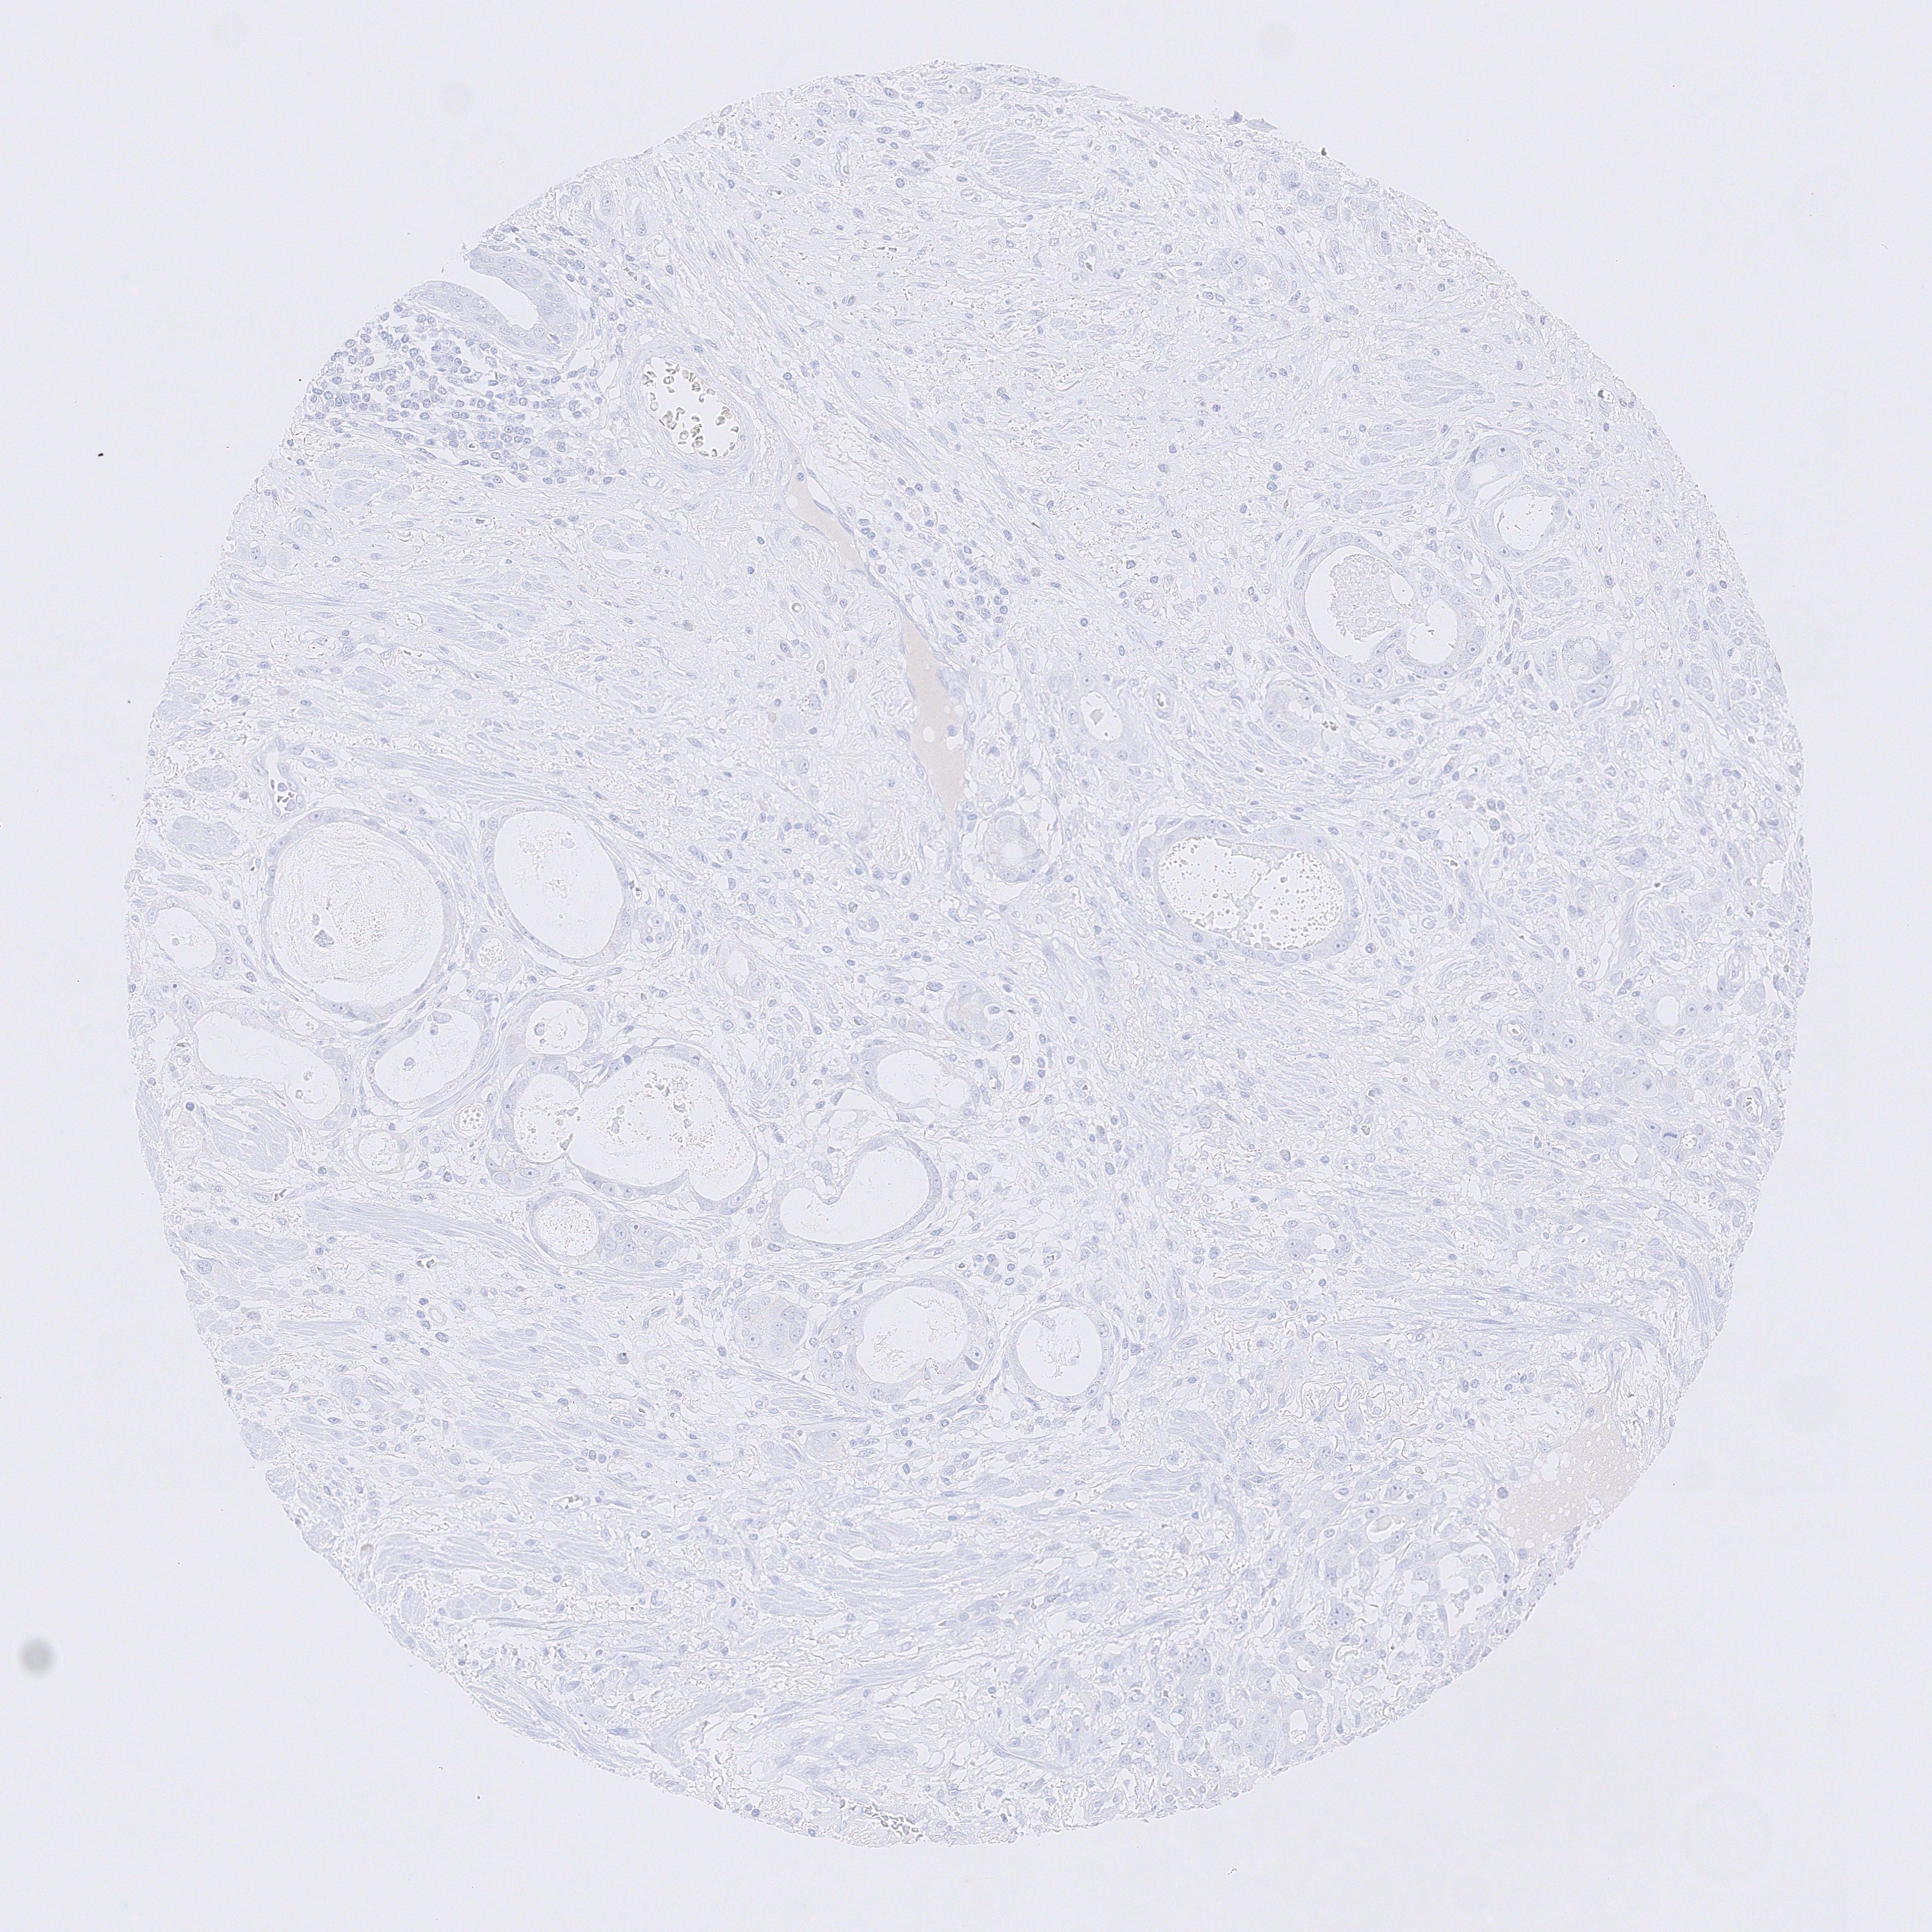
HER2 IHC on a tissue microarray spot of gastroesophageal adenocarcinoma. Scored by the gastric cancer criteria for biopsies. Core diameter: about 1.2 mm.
IHC score: 0
Interpretation: negative